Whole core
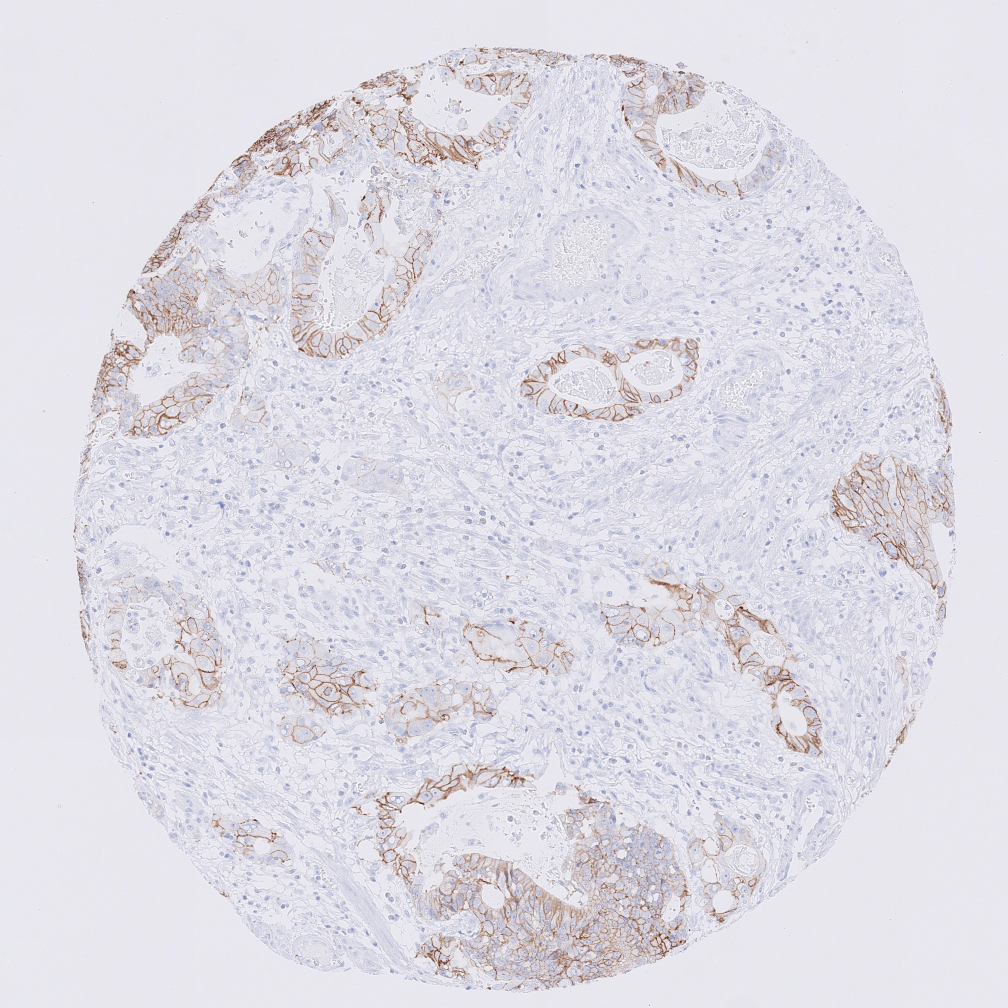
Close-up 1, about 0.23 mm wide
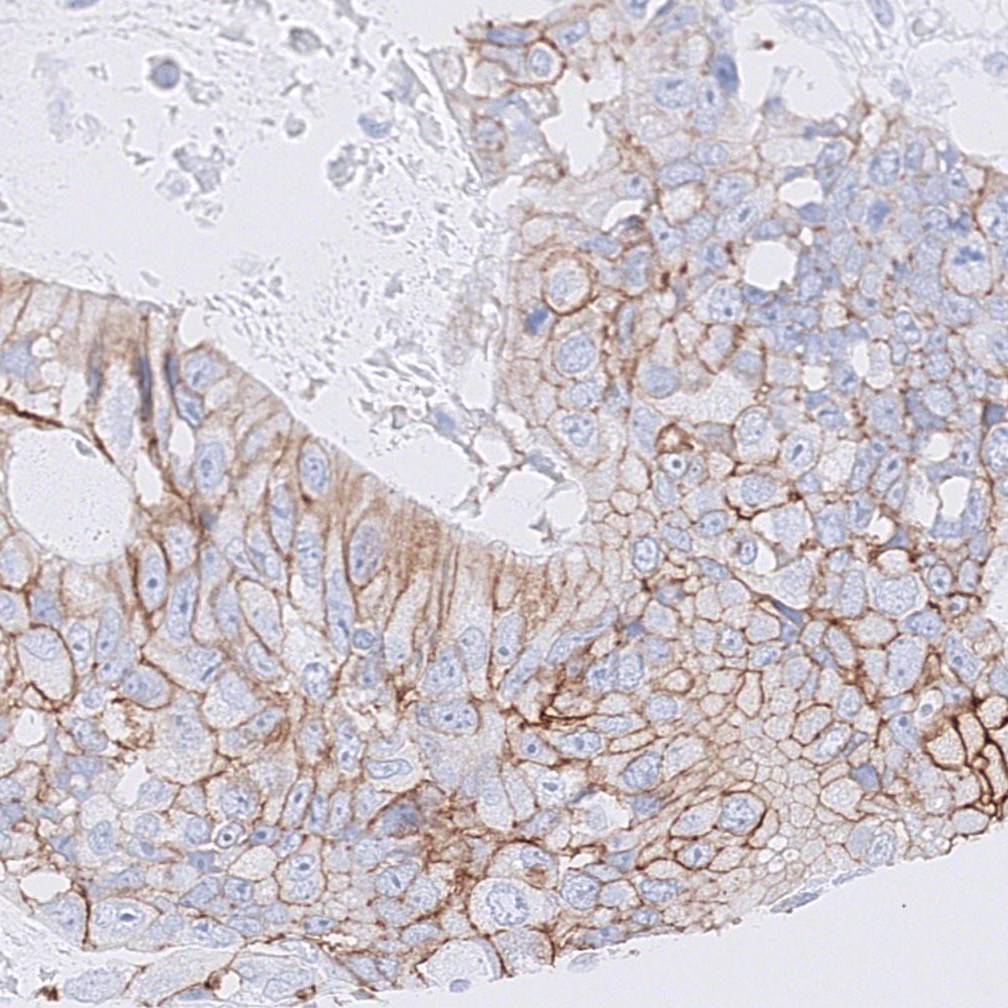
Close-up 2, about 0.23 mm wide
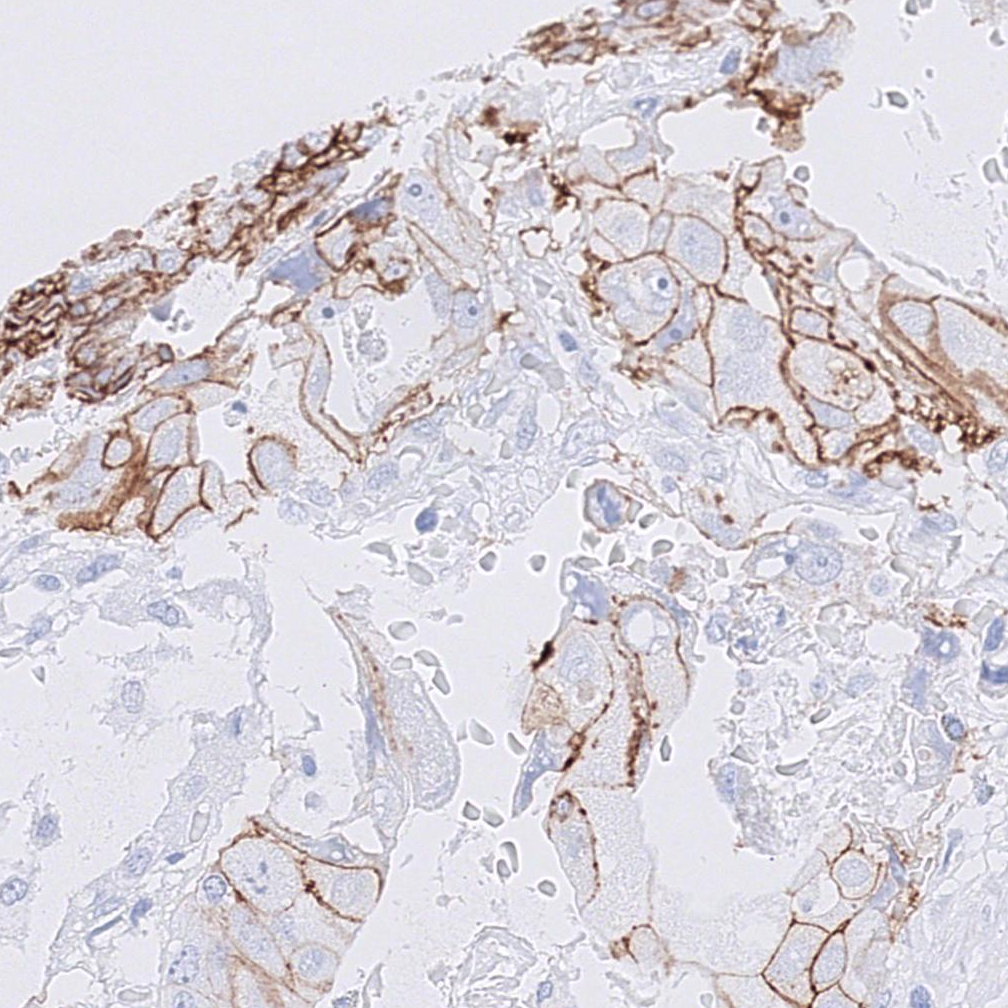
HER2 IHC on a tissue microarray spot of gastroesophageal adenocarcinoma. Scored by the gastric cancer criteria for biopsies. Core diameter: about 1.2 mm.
IHC score: 3+
Interpretation: positive